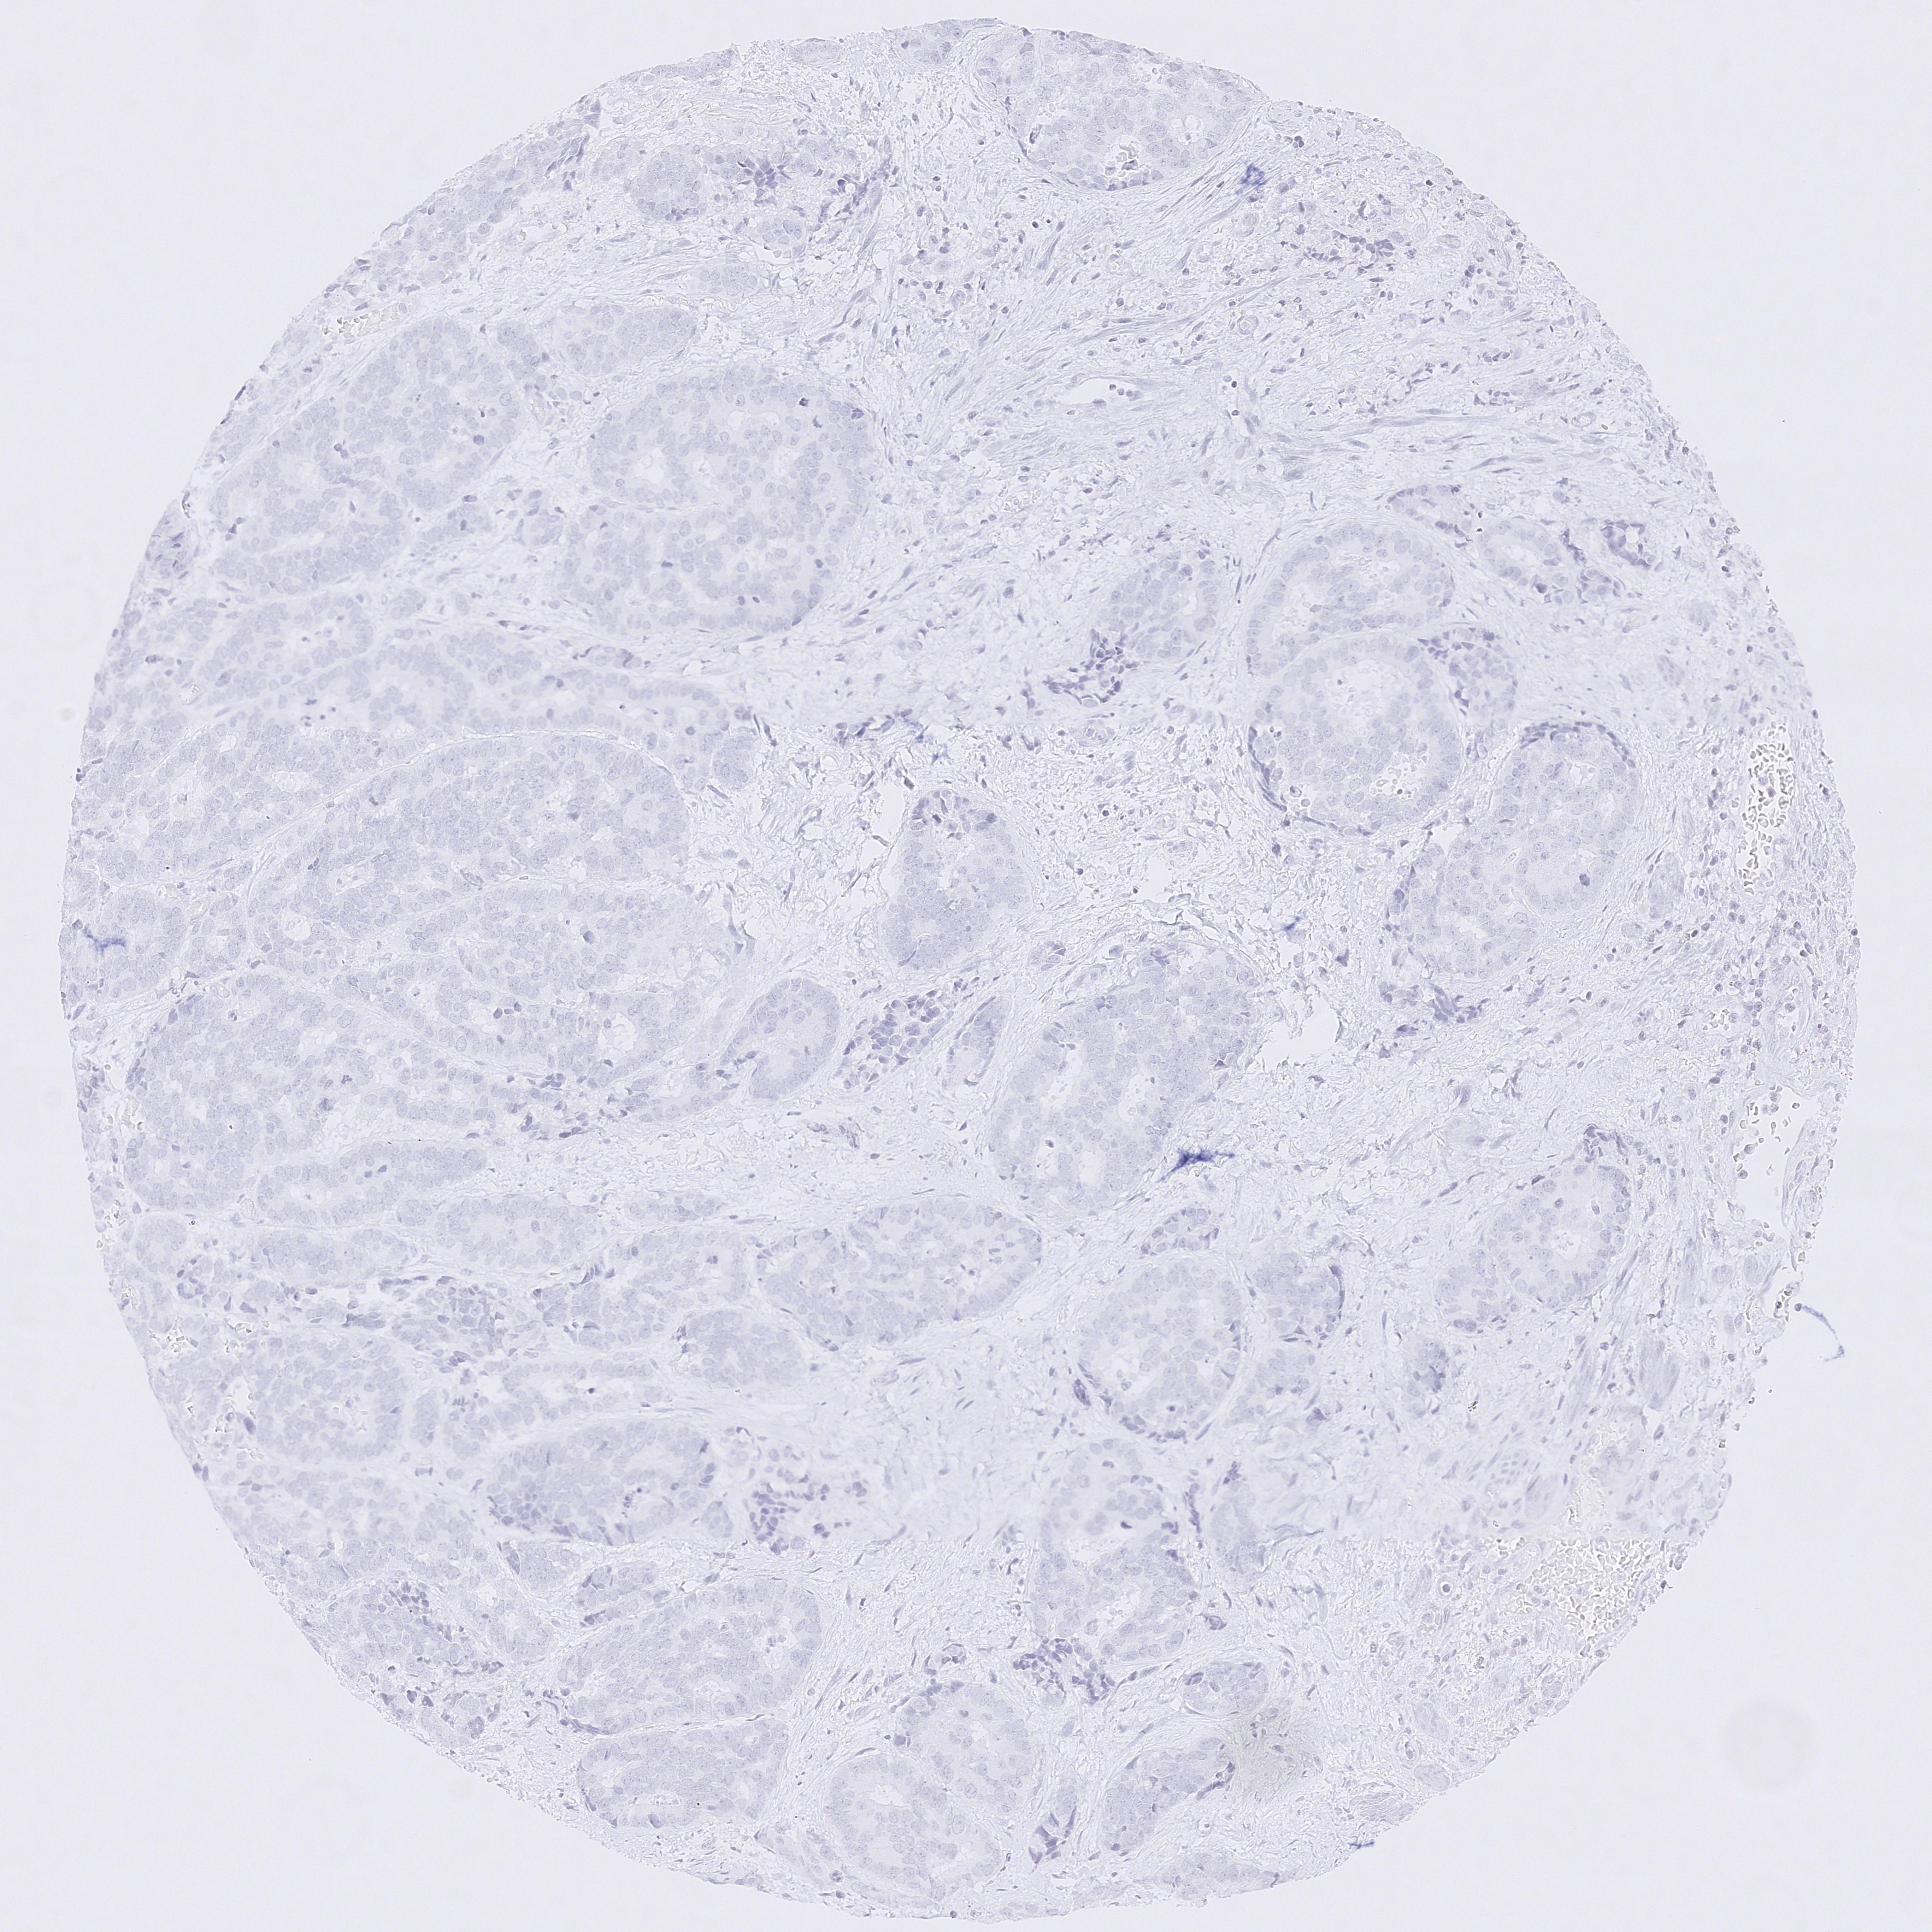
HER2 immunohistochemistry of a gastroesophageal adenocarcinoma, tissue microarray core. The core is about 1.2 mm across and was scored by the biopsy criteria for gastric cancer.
HER2 IHC score: 0
Interpretation: negative